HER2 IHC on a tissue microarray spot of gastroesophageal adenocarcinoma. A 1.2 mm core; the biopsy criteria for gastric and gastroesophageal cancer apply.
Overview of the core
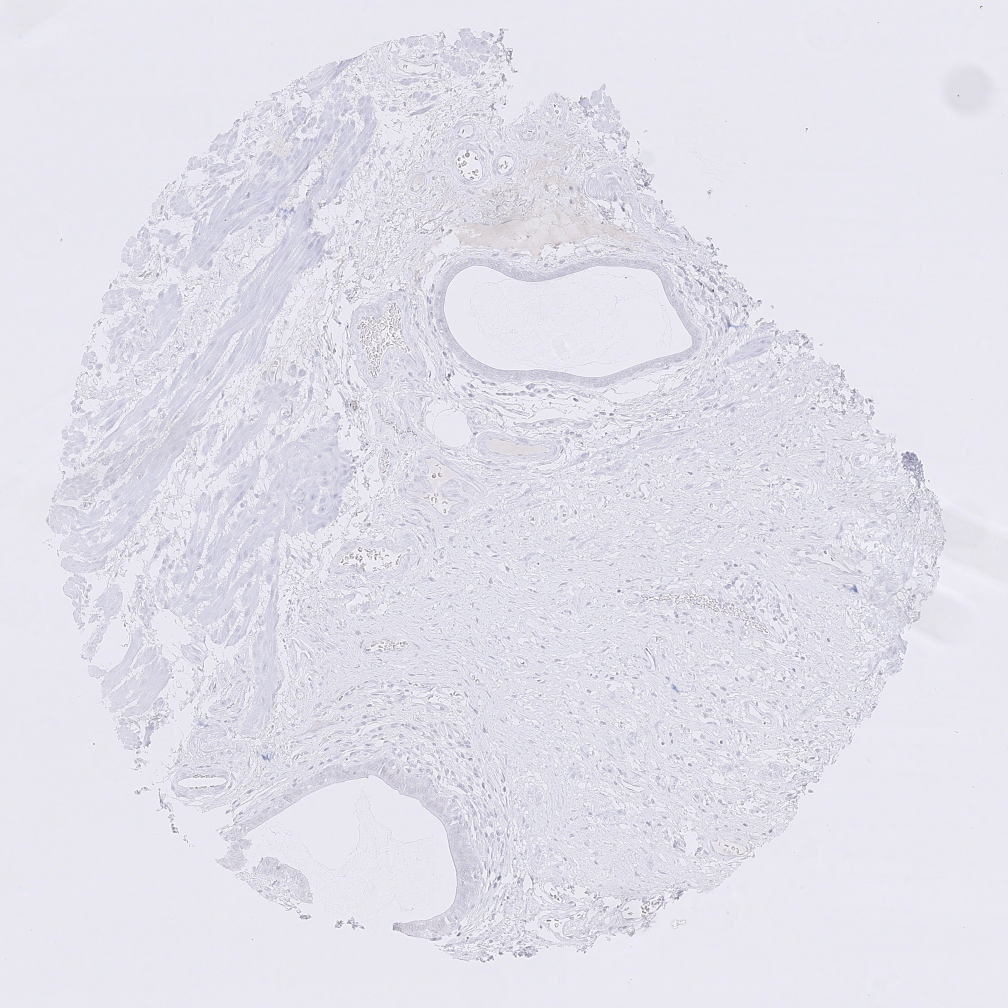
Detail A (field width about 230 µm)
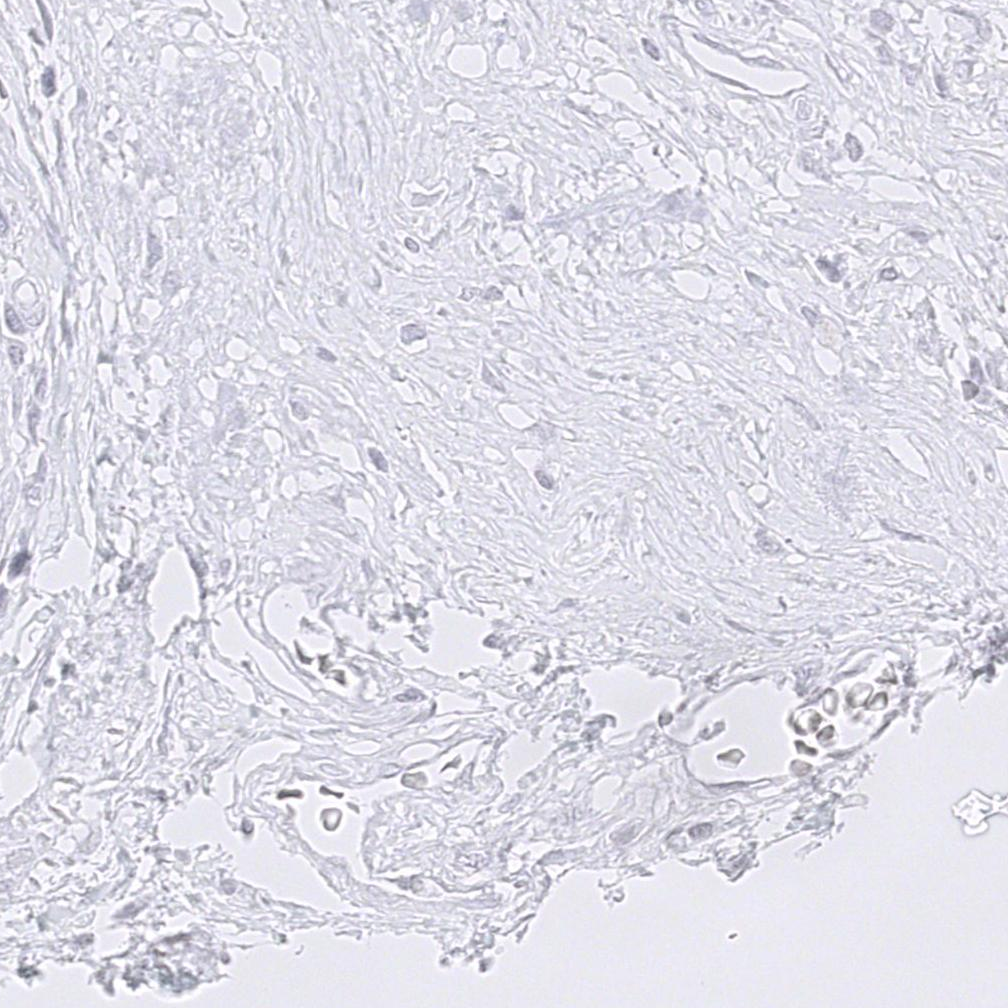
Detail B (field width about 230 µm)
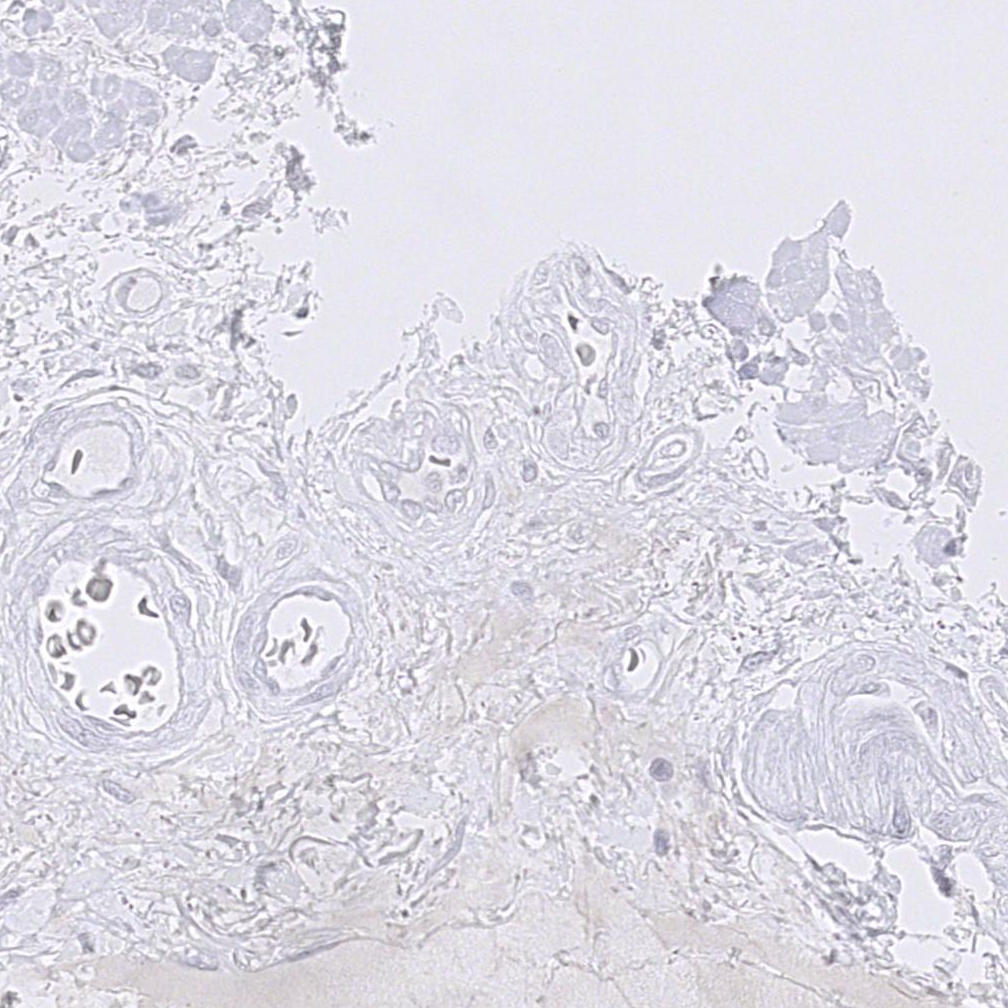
HER2 IHC score 0, negative.